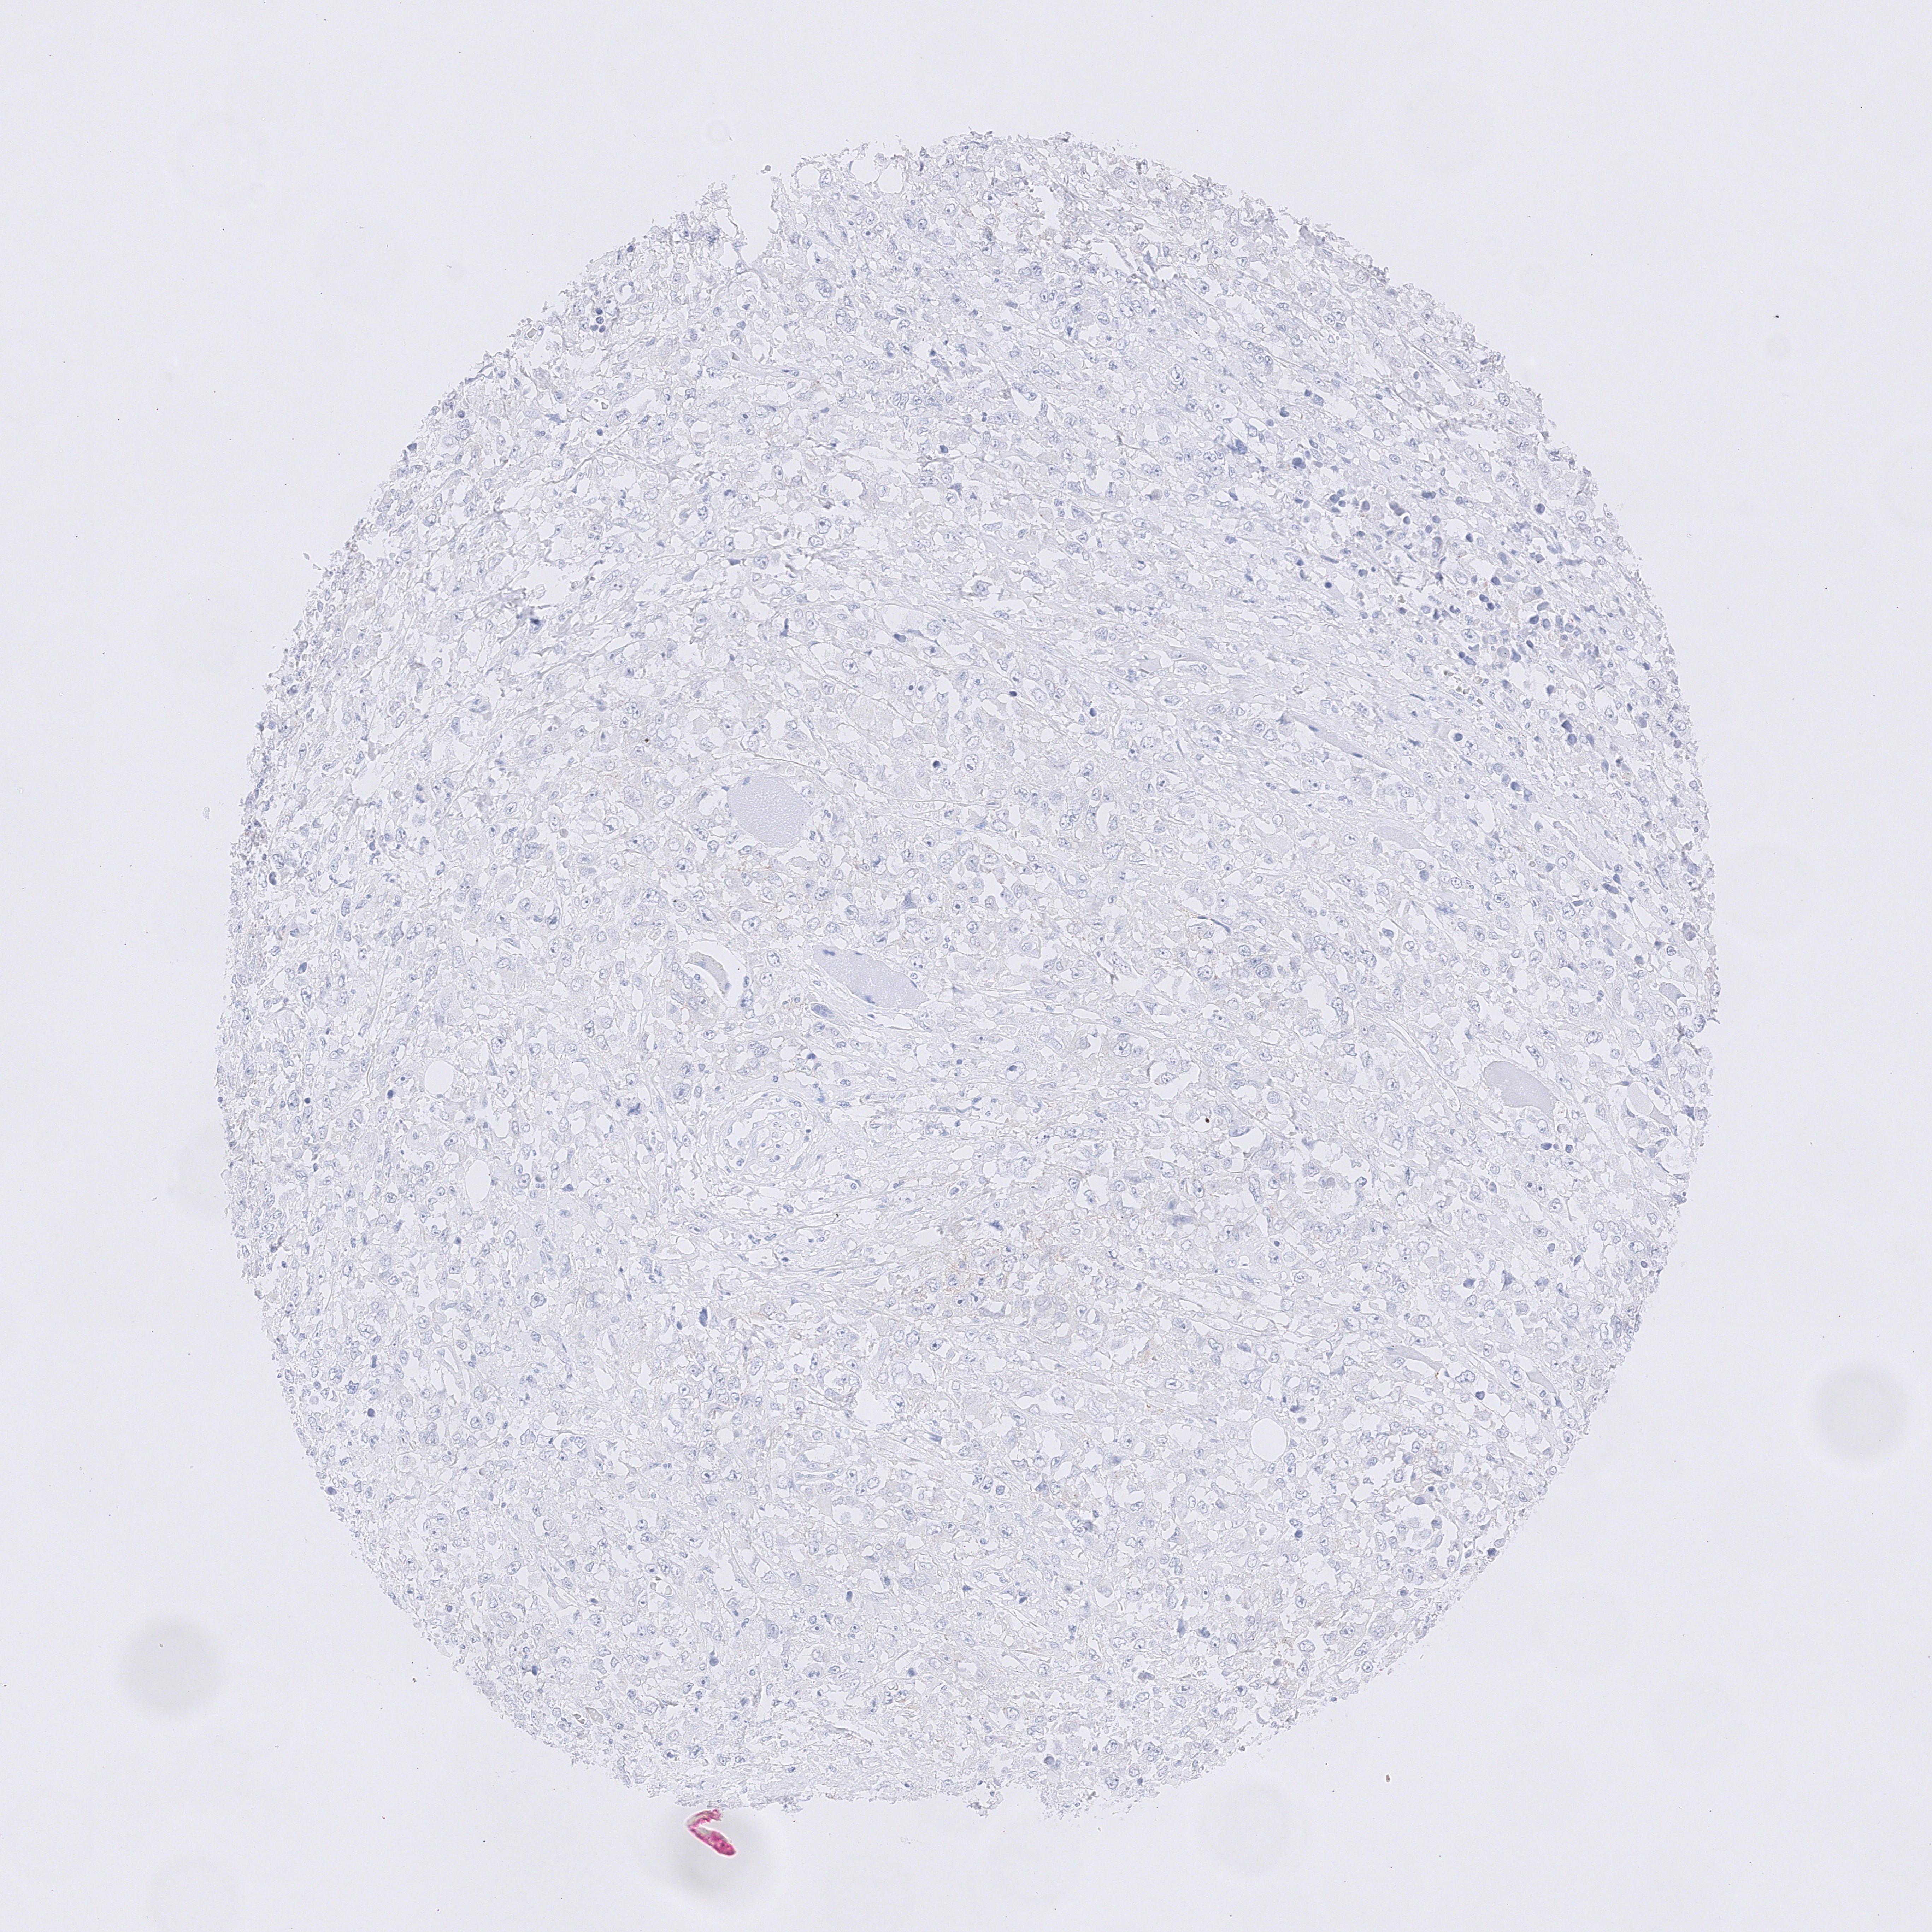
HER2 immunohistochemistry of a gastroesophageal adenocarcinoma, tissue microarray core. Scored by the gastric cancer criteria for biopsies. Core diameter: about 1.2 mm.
HER2 status: negative